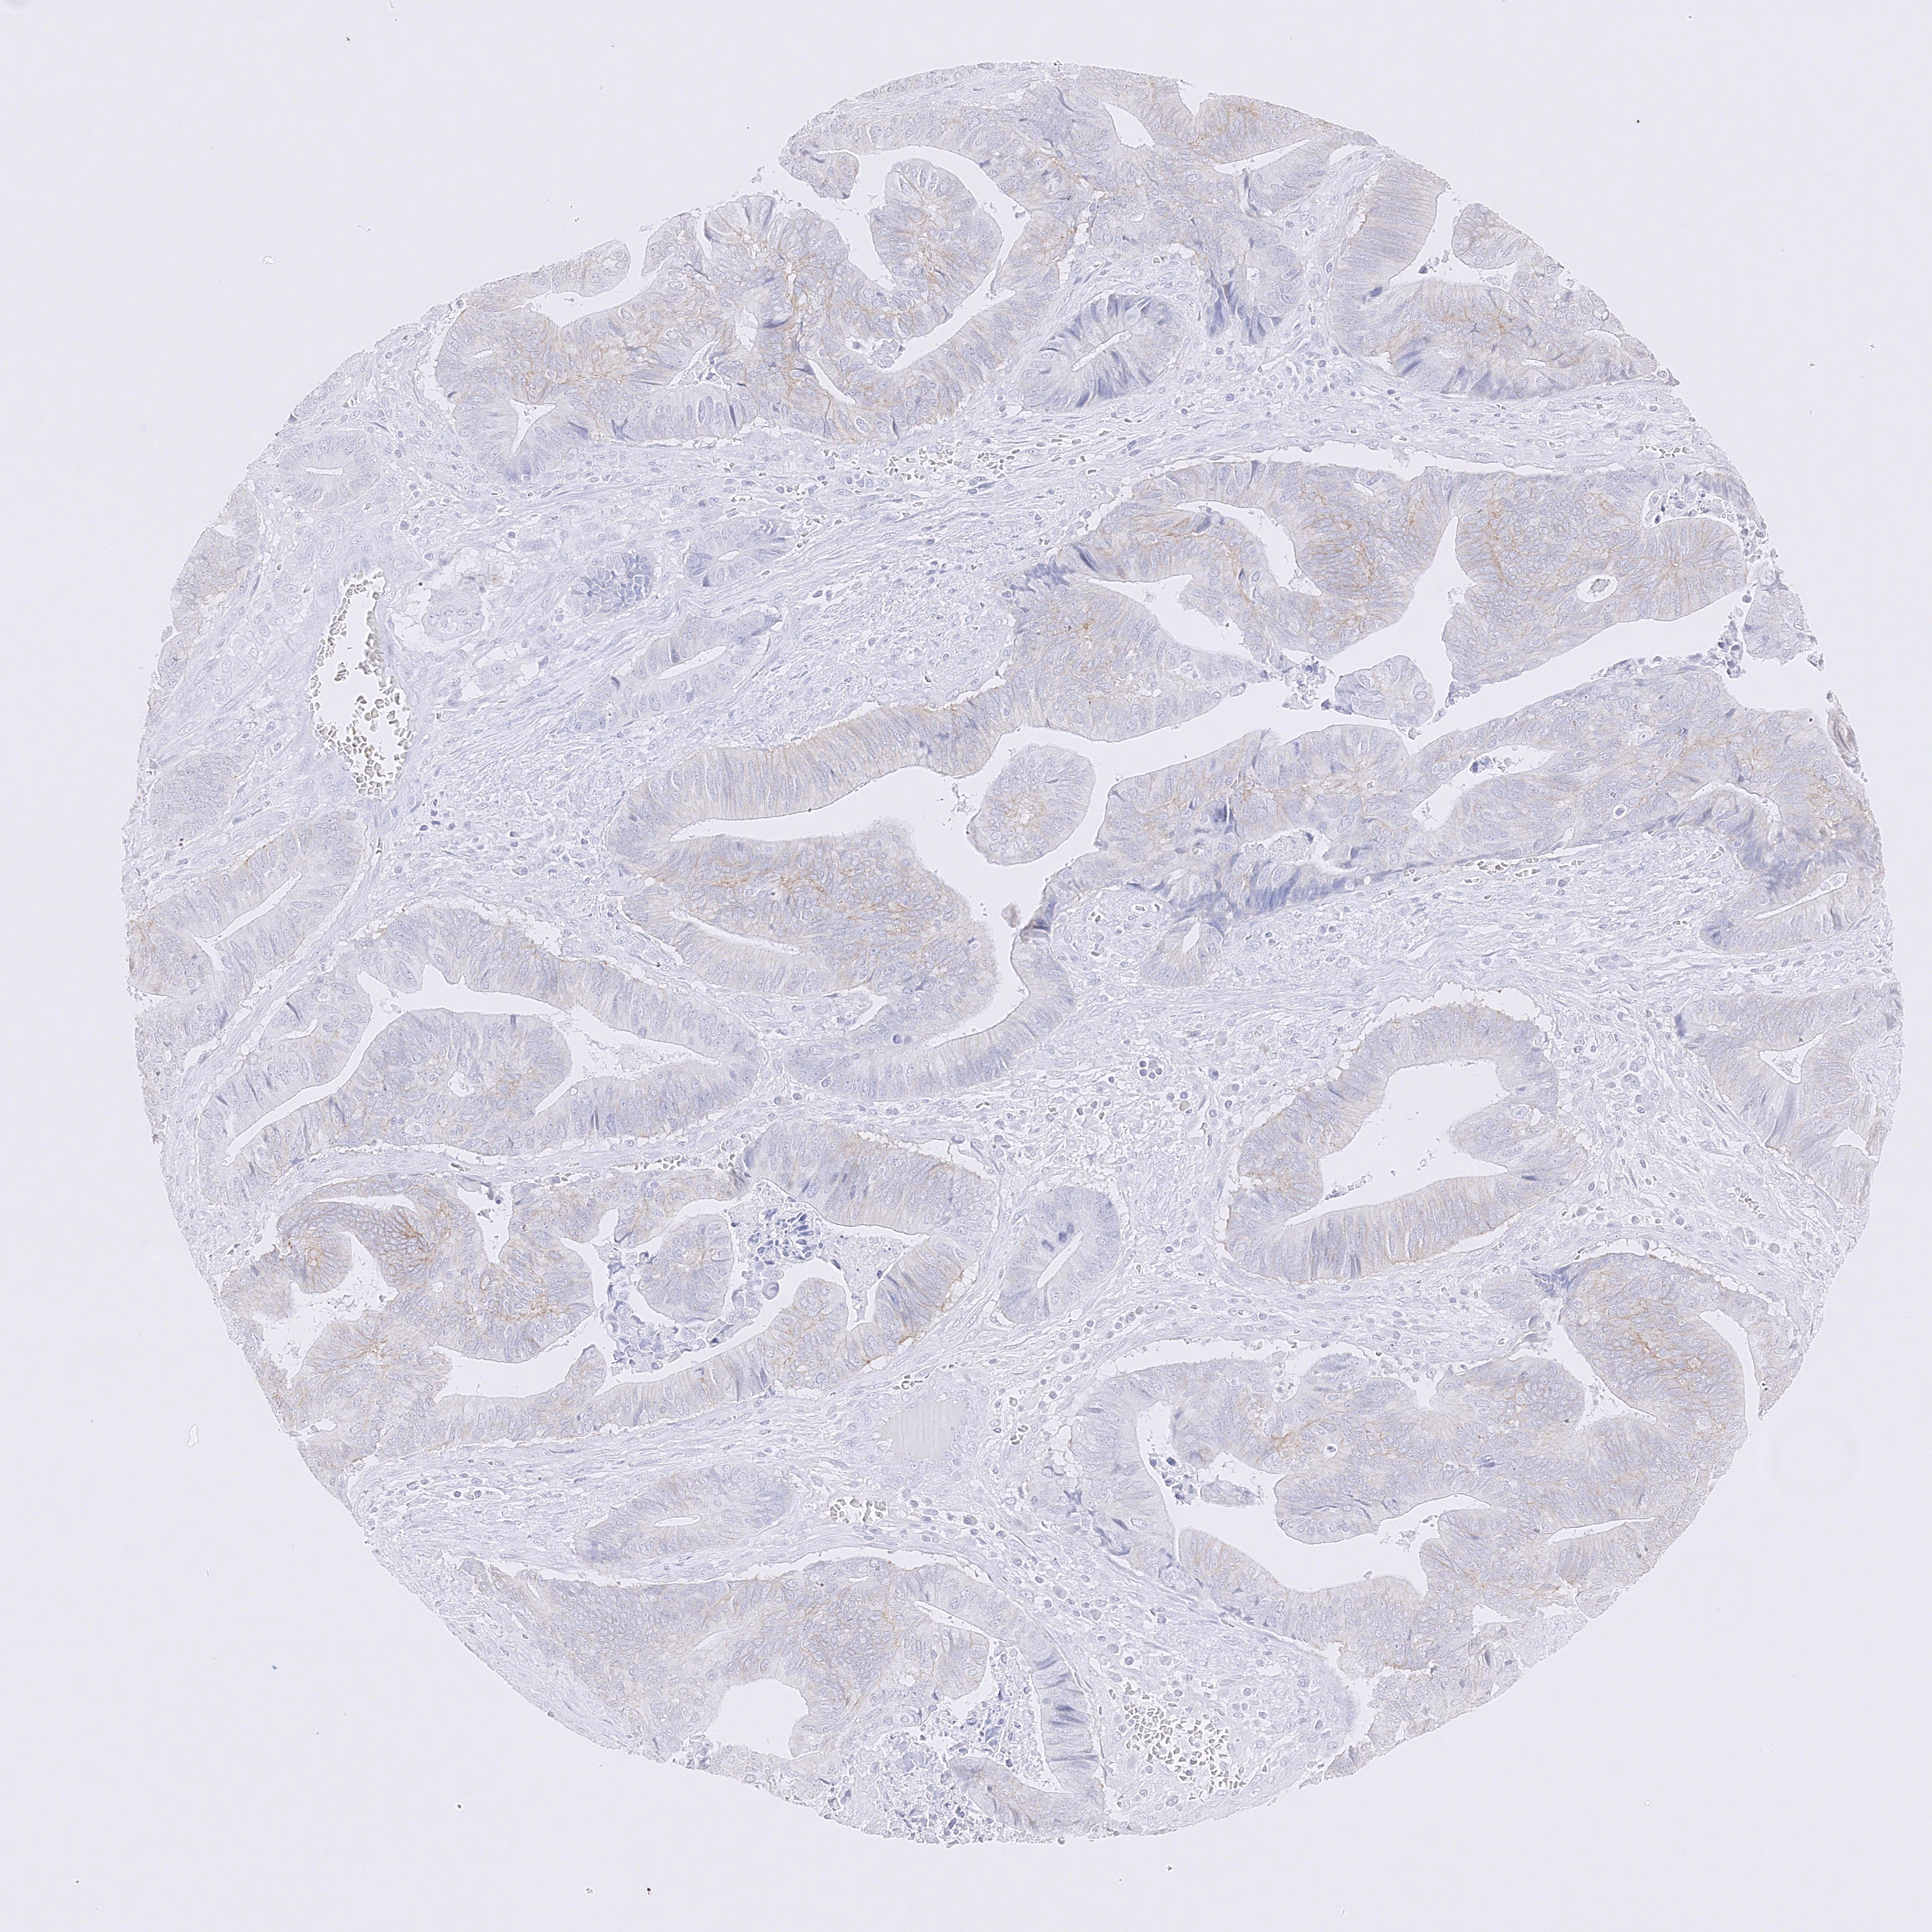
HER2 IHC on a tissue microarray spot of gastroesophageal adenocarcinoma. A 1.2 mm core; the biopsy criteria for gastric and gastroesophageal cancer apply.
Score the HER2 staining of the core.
Score 0, which is negative.